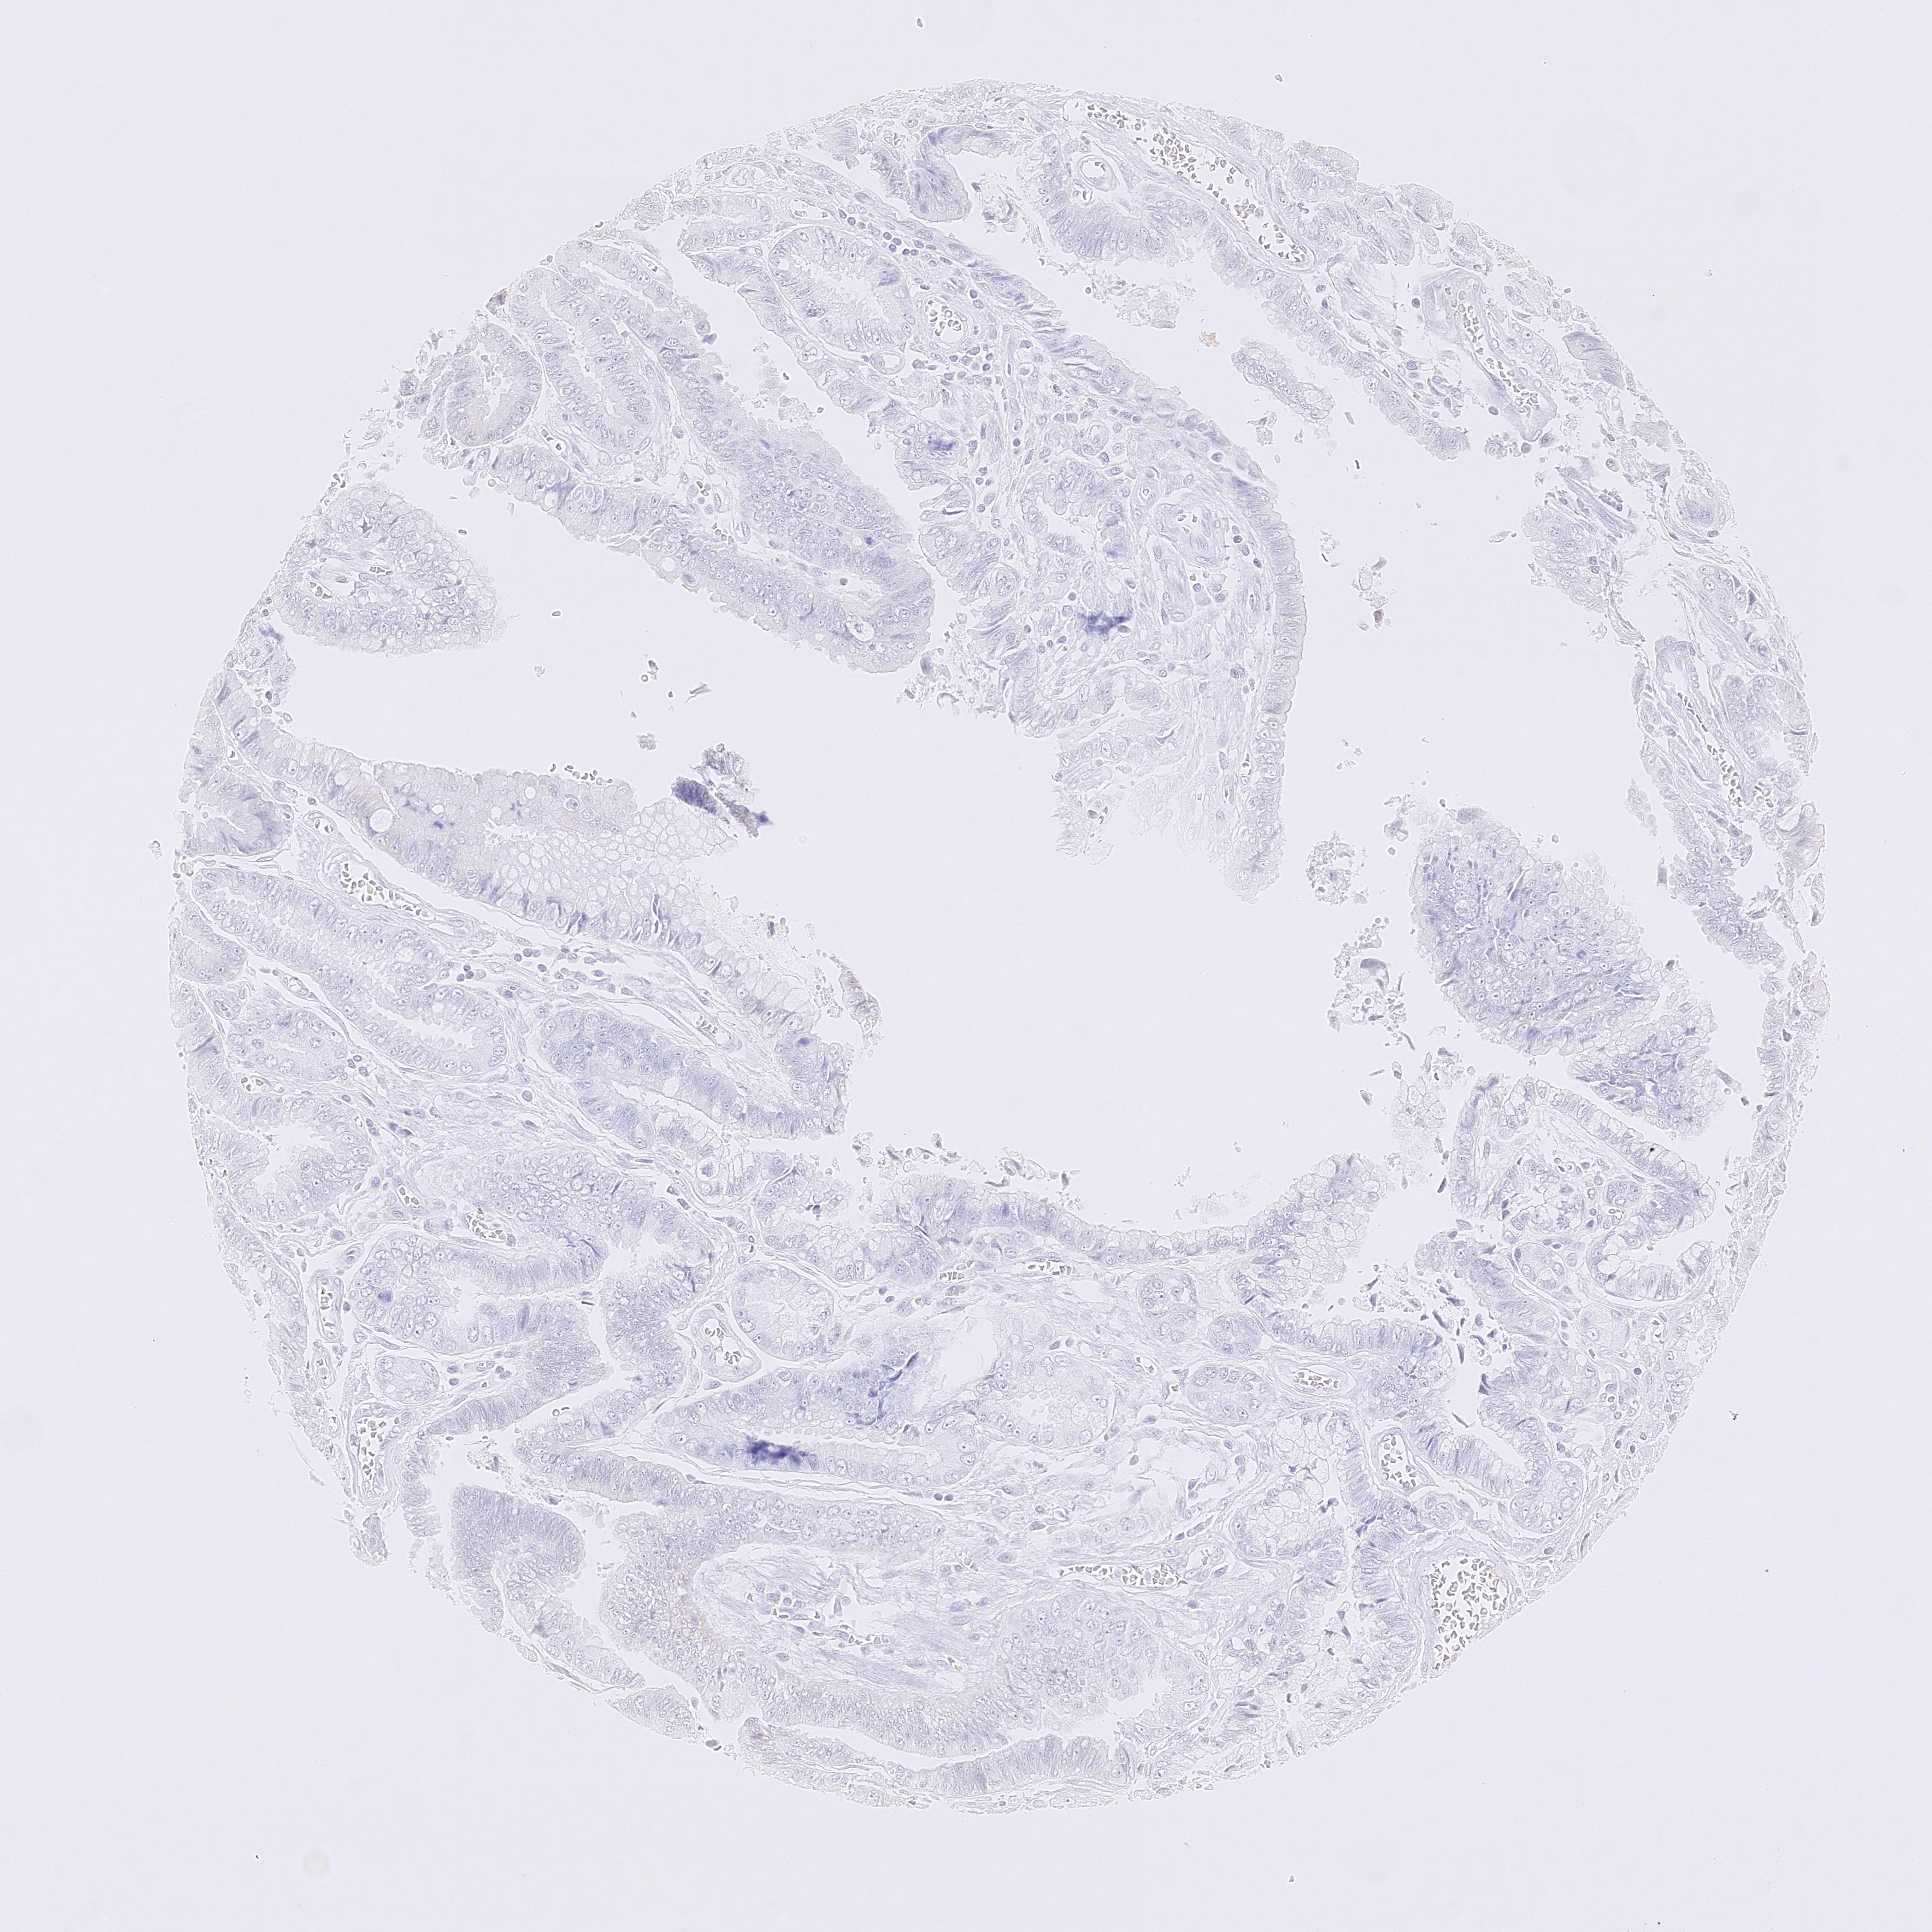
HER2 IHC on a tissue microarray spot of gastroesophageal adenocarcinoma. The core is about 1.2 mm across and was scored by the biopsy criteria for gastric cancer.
Negative for HER2 by immunohistochemistry (score 0).